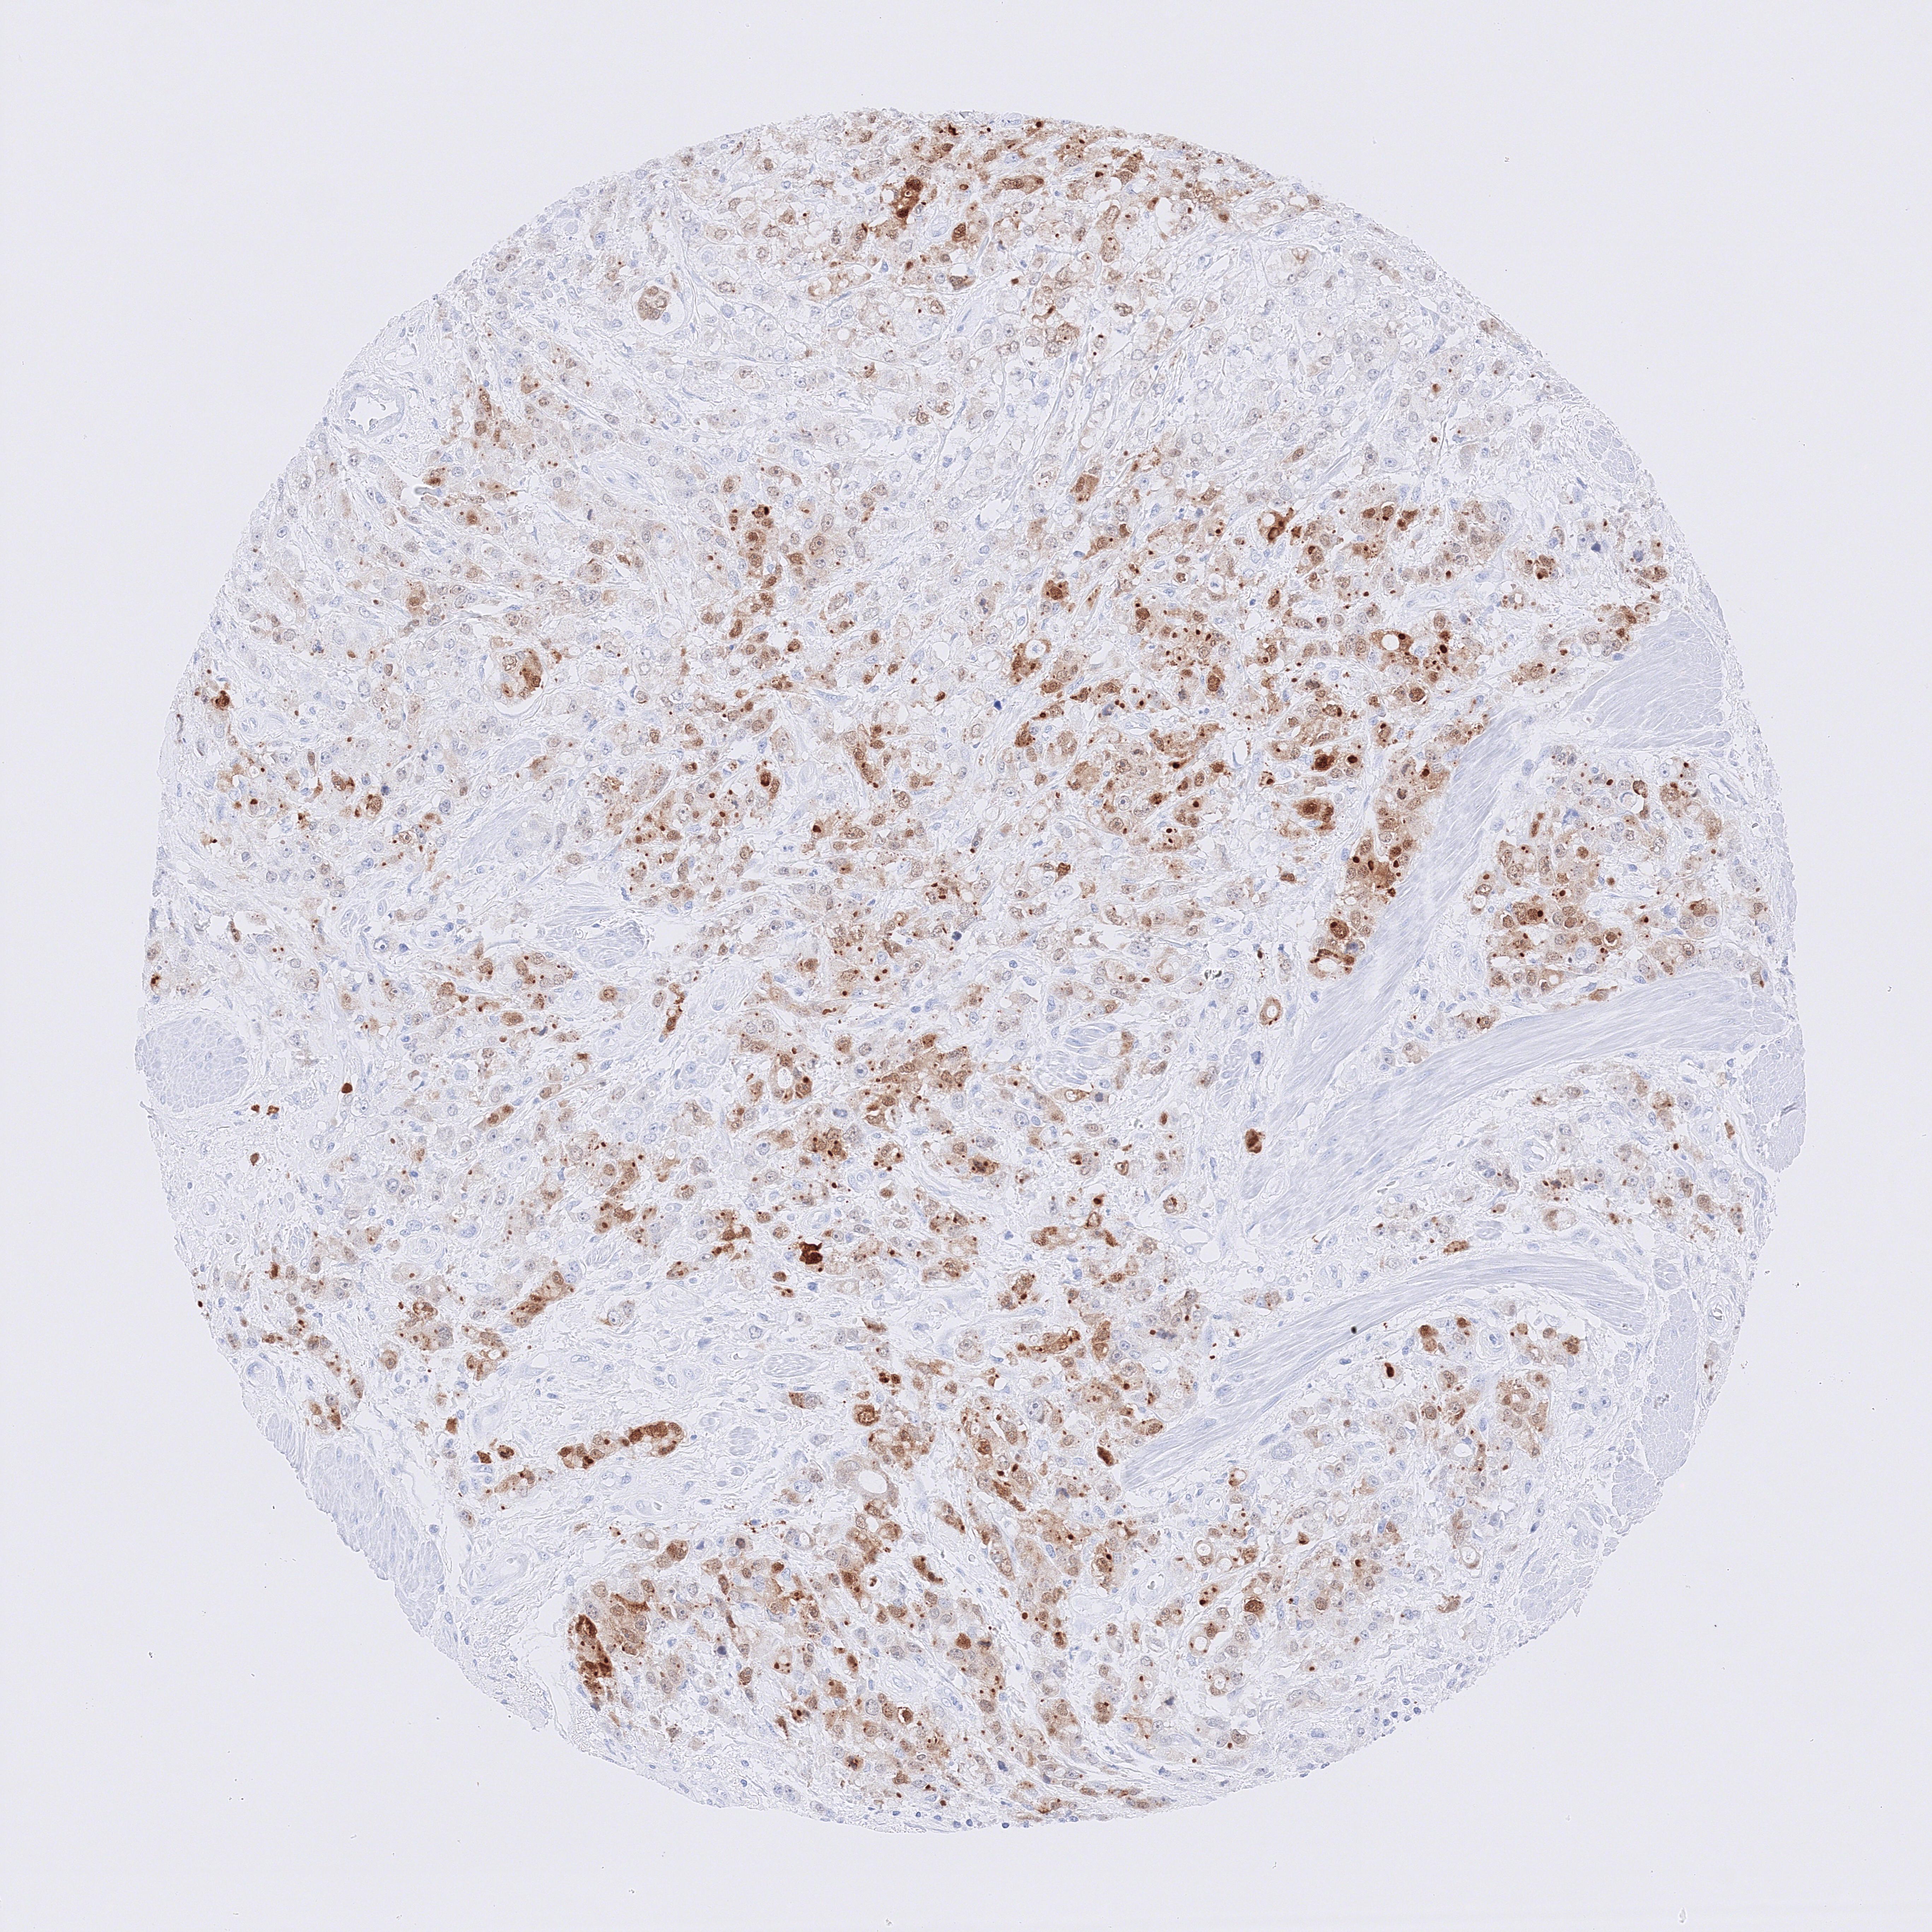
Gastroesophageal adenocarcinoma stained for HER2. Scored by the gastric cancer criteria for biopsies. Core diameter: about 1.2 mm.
Negative for HER2 by immunohistochemistry (score 1+).